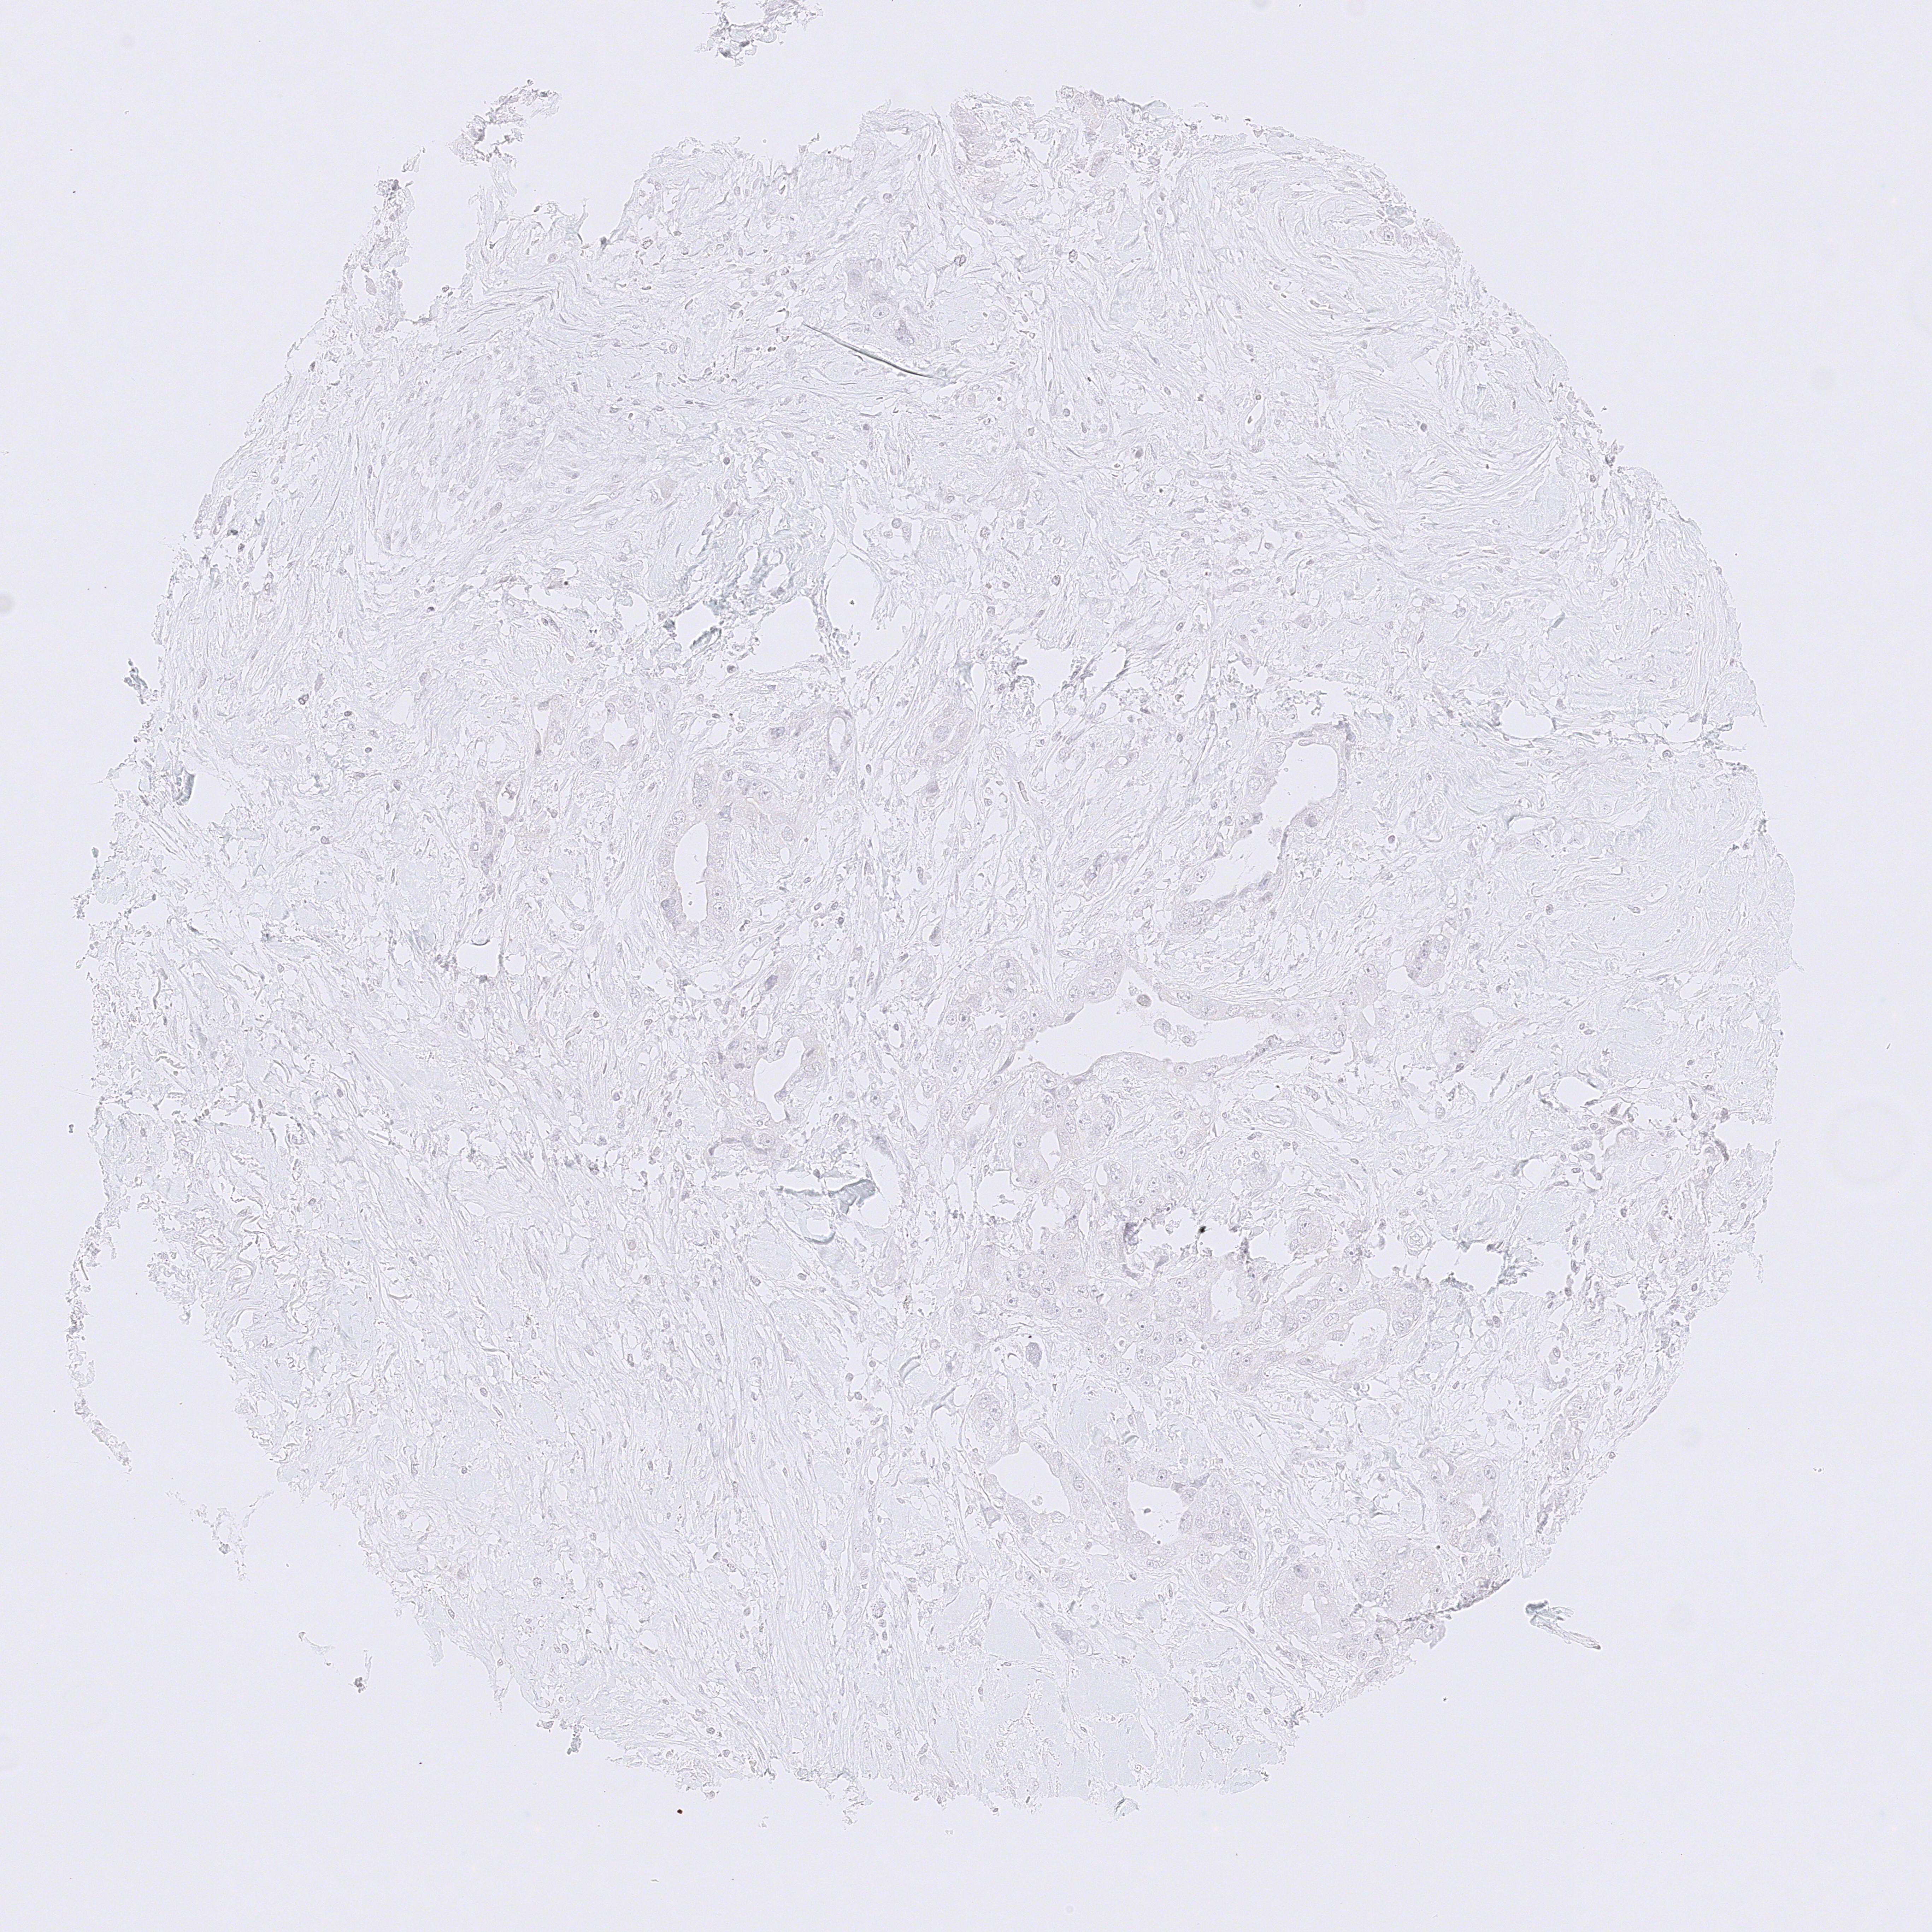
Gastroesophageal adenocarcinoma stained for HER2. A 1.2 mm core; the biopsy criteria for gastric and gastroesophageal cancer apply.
IHC score 0, defined as no group of 5 or more tumor cells with membrane staining. The result is negative.